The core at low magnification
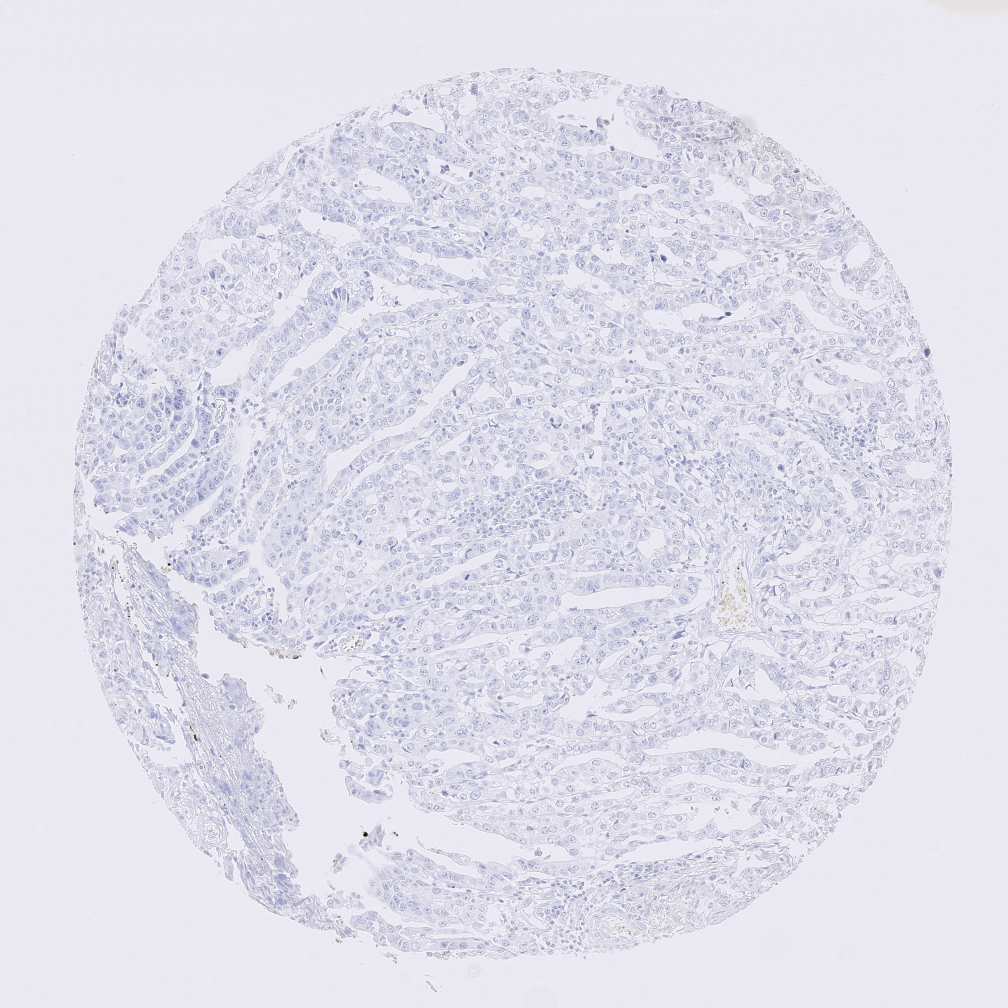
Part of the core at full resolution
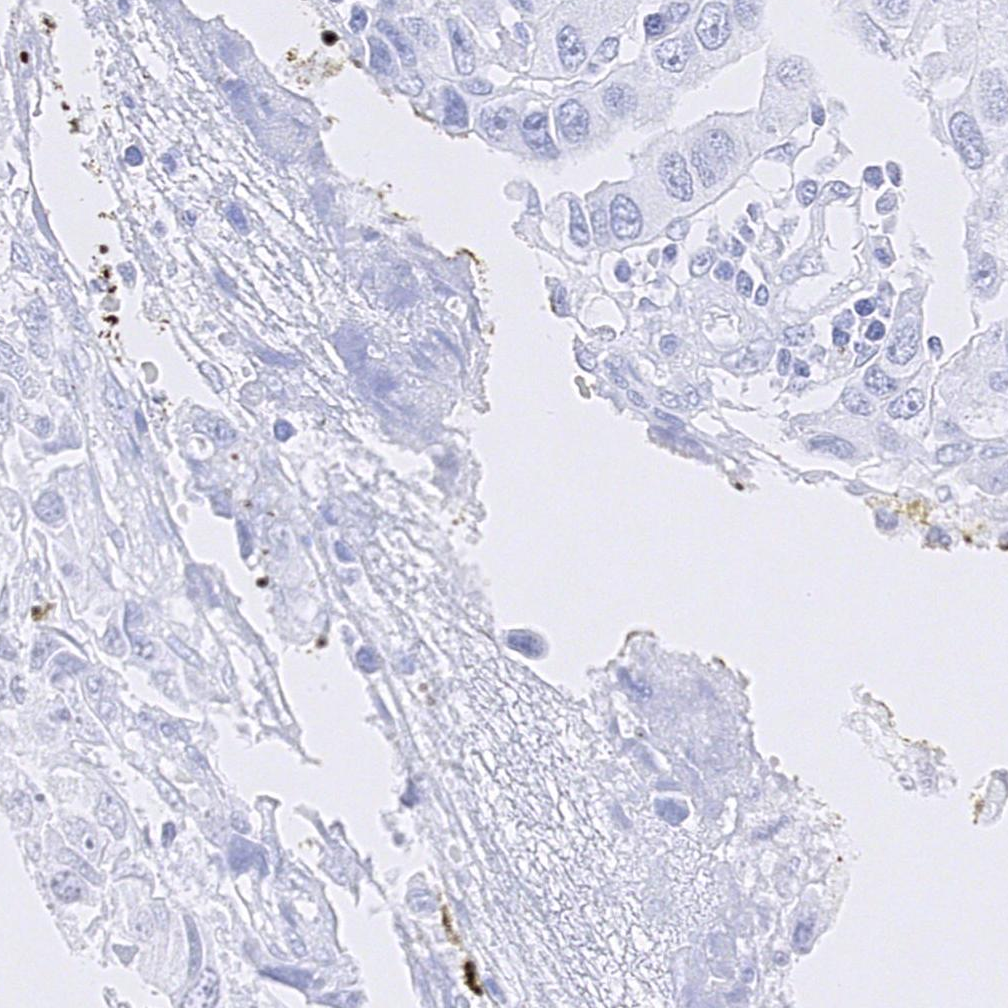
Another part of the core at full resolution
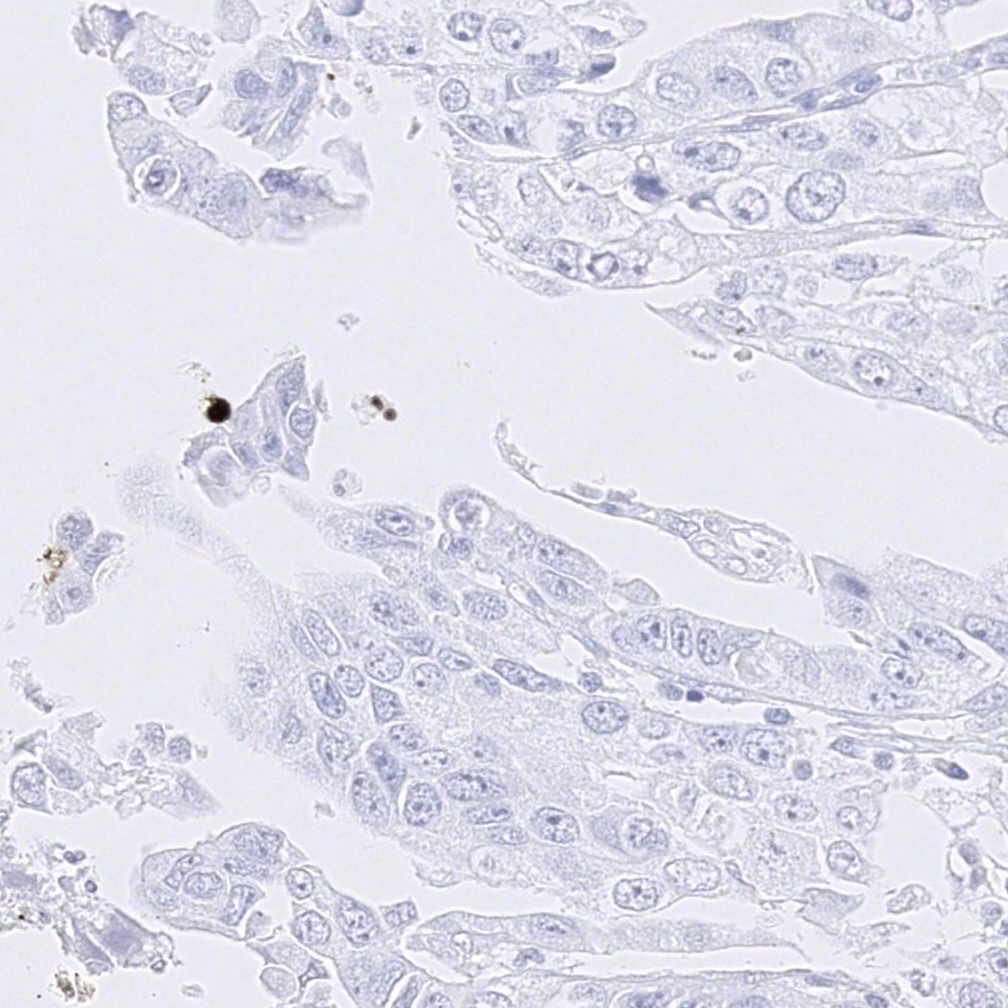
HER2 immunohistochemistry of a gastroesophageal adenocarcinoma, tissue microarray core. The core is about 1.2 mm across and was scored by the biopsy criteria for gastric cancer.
HER2 score: 0
Interpretation: negative